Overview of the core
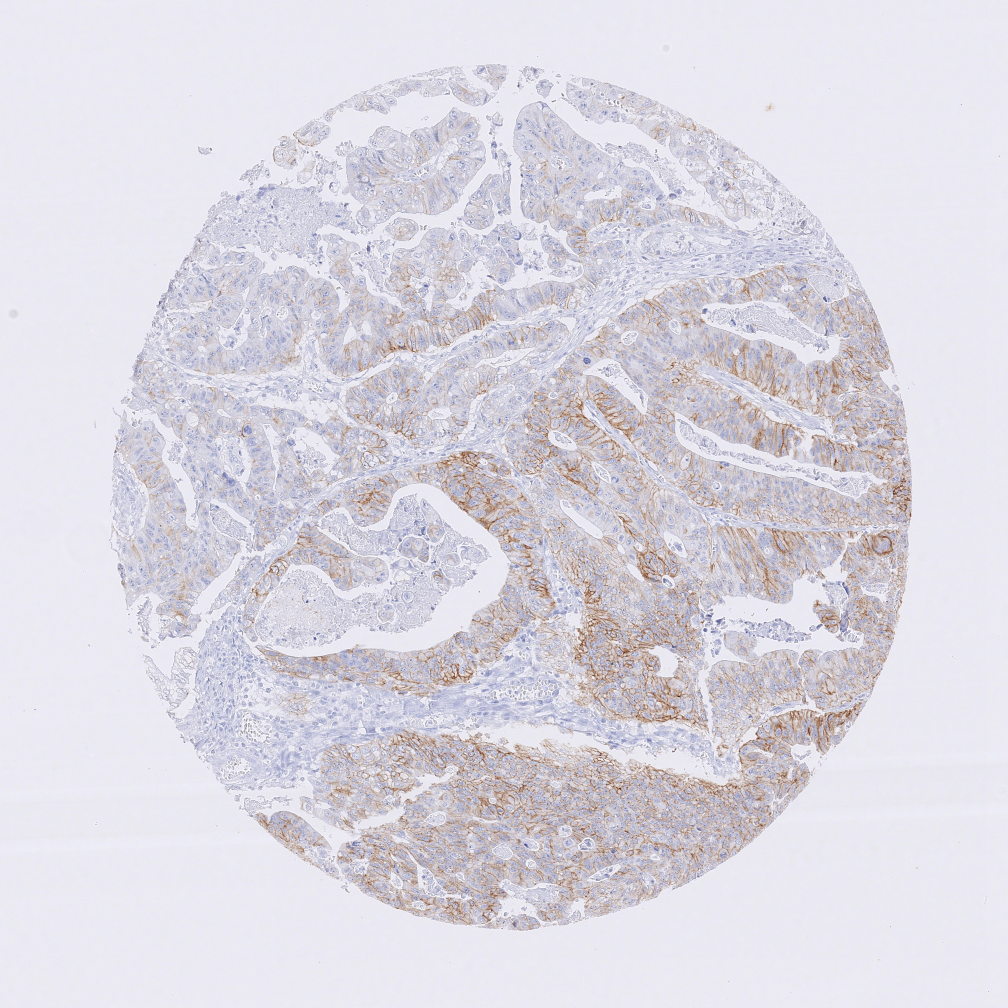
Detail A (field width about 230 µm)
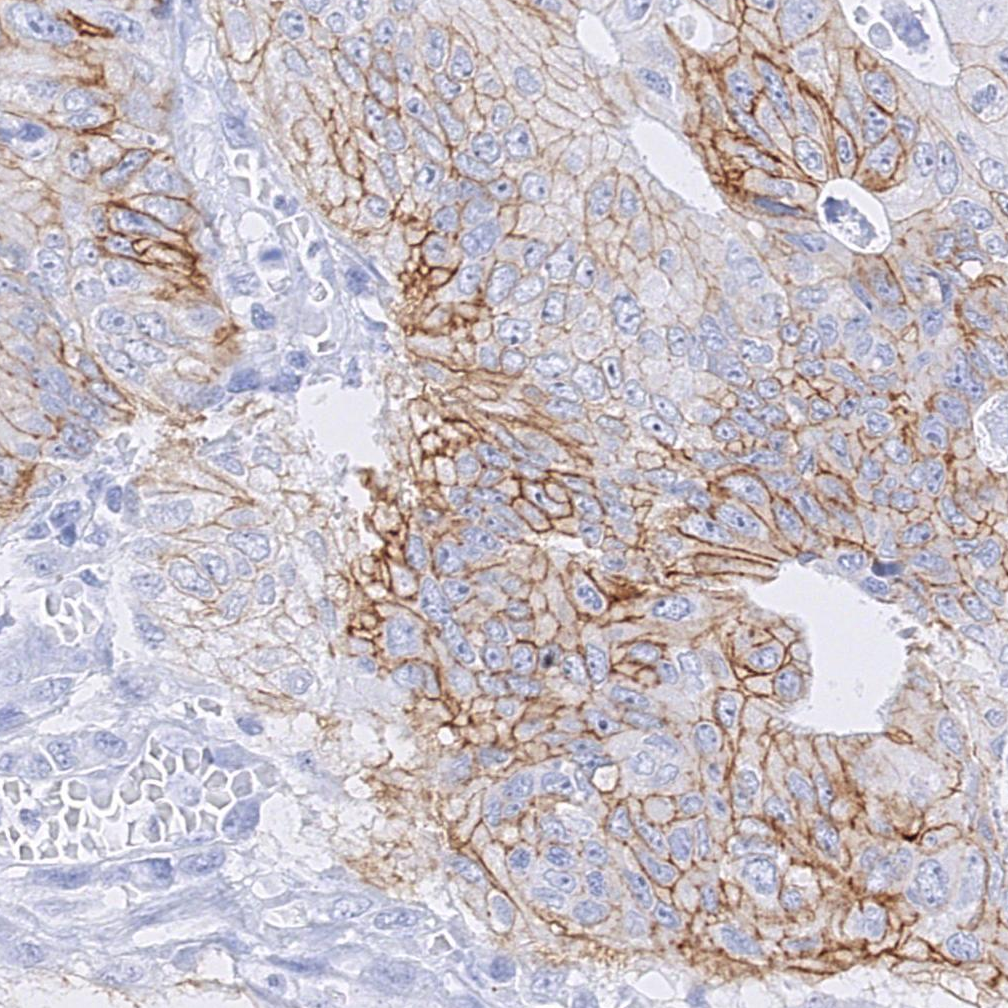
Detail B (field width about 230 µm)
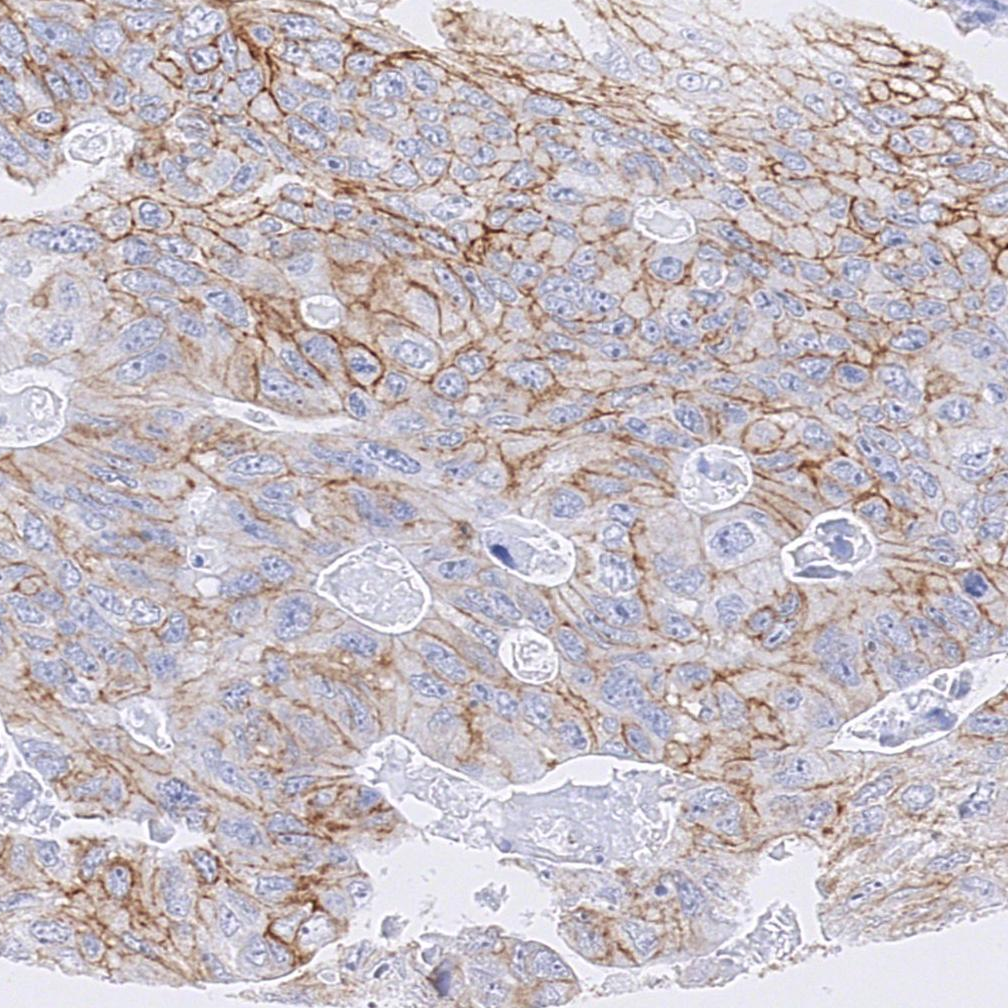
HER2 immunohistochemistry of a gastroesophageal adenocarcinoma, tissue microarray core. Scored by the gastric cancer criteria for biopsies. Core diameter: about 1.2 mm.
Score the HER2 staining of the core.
HER2 IHC score: 2+, equivocal. This score means a cluster of 5 or more tumor cells with weak to moderate membrane staining, complete, basolateral or lateral.
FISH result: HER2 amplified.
The final HER2 status is positive.